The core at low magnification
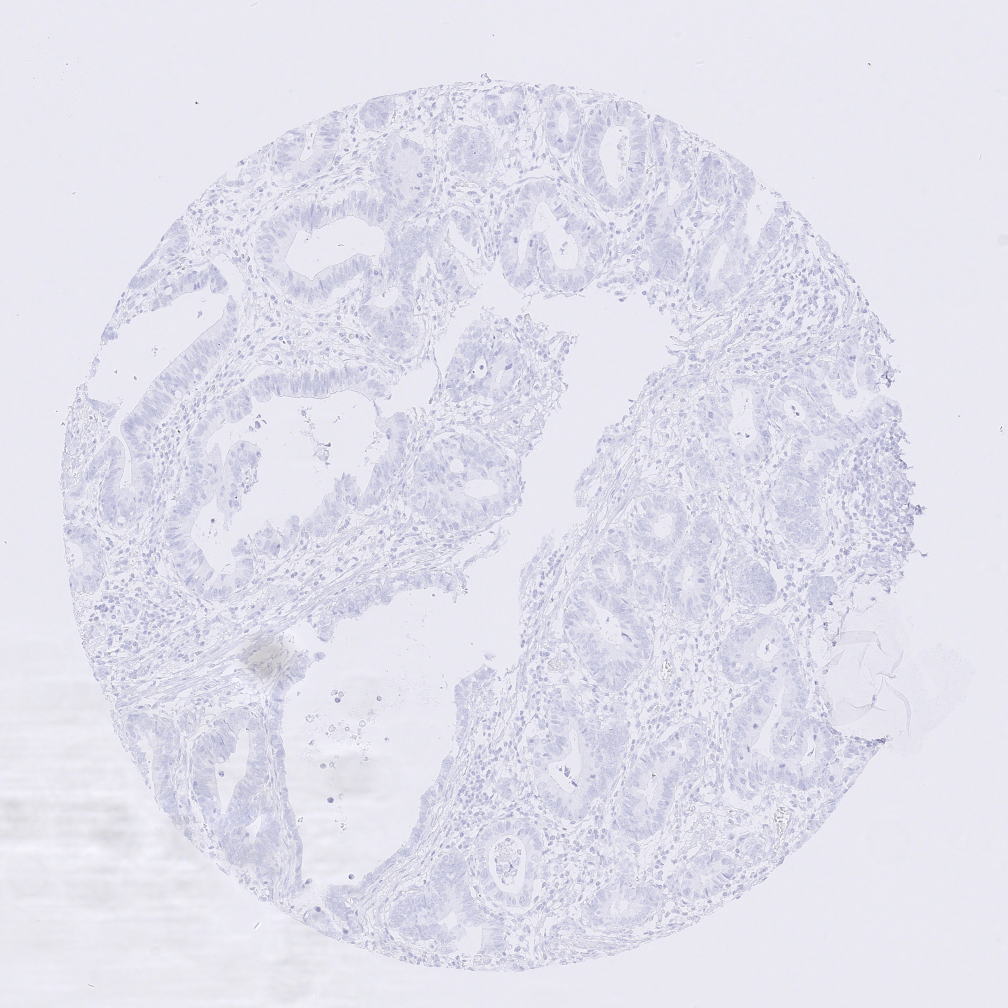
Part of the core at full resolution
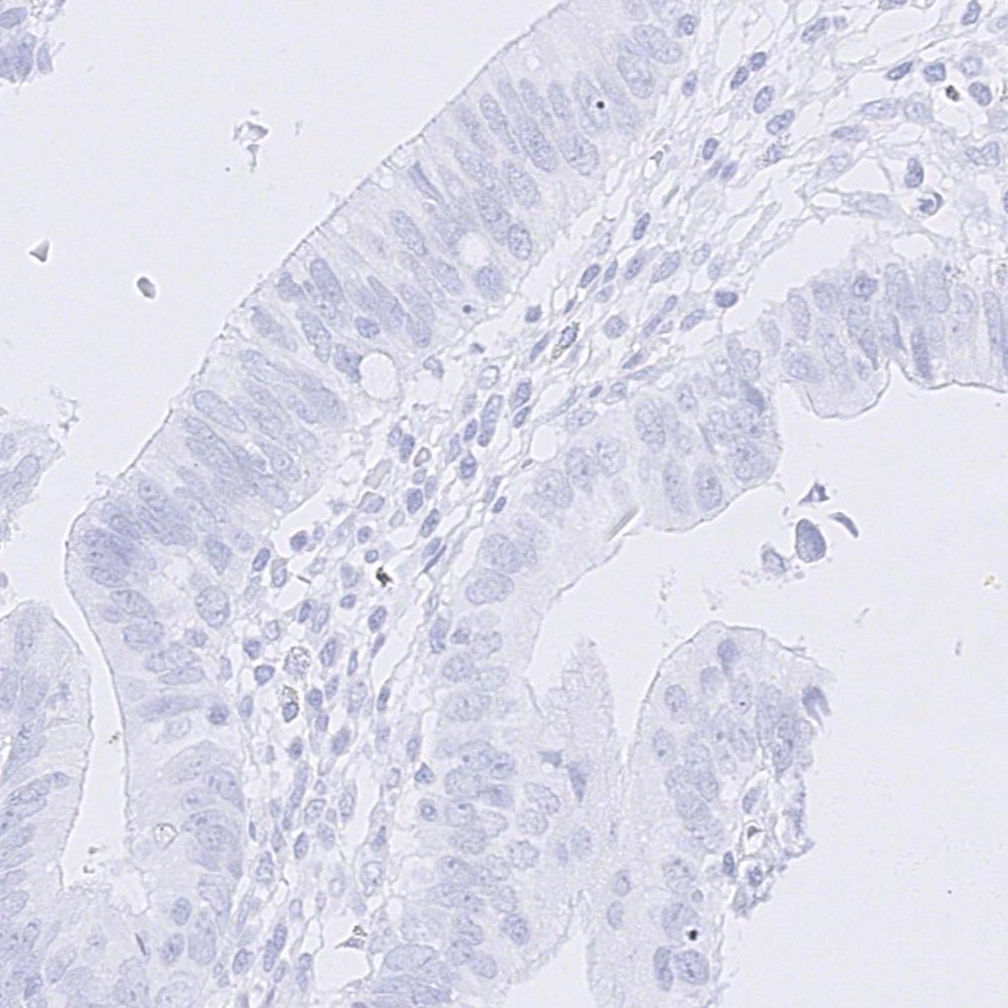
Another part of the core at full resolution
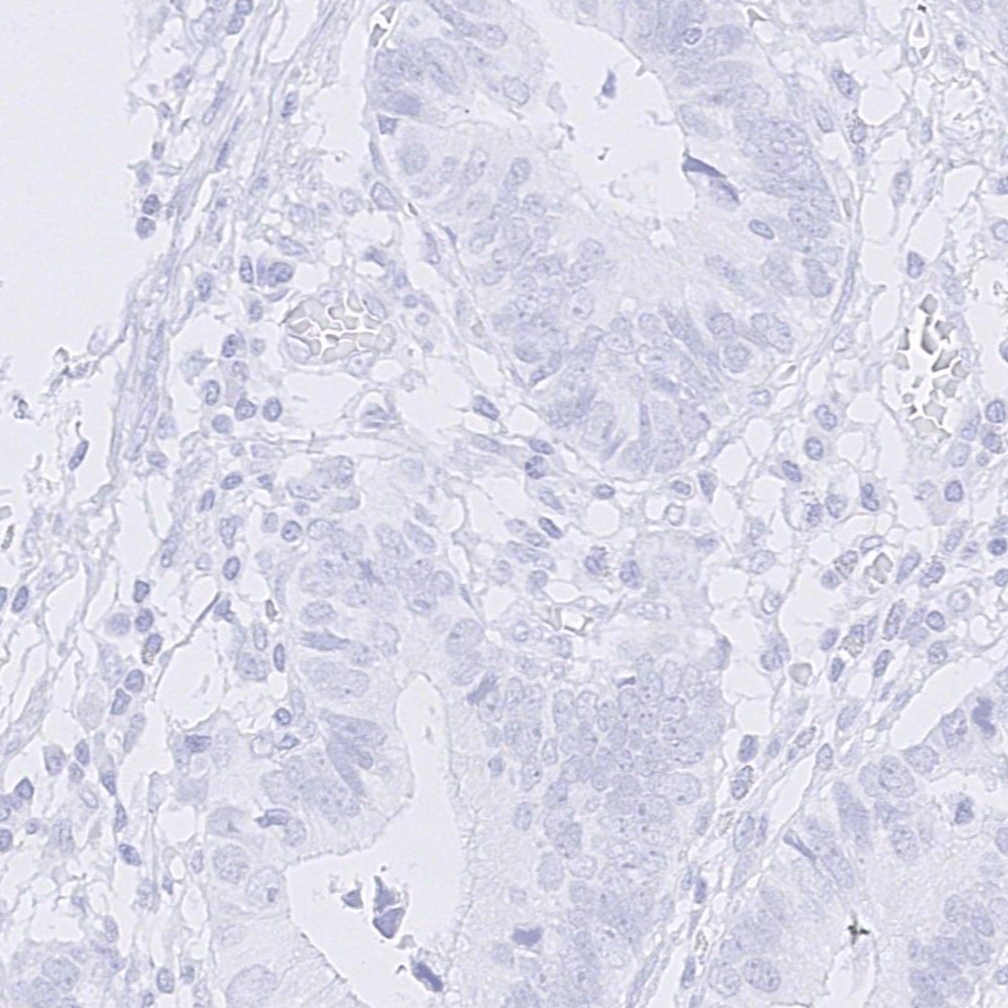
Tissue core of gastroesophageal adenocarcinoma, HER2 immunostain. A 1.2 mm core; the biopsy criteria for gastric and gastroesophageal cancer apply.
HER2 IHC score: 0, negative. This score means no membrane staining, or staining in fewer than 5 tumor cells.